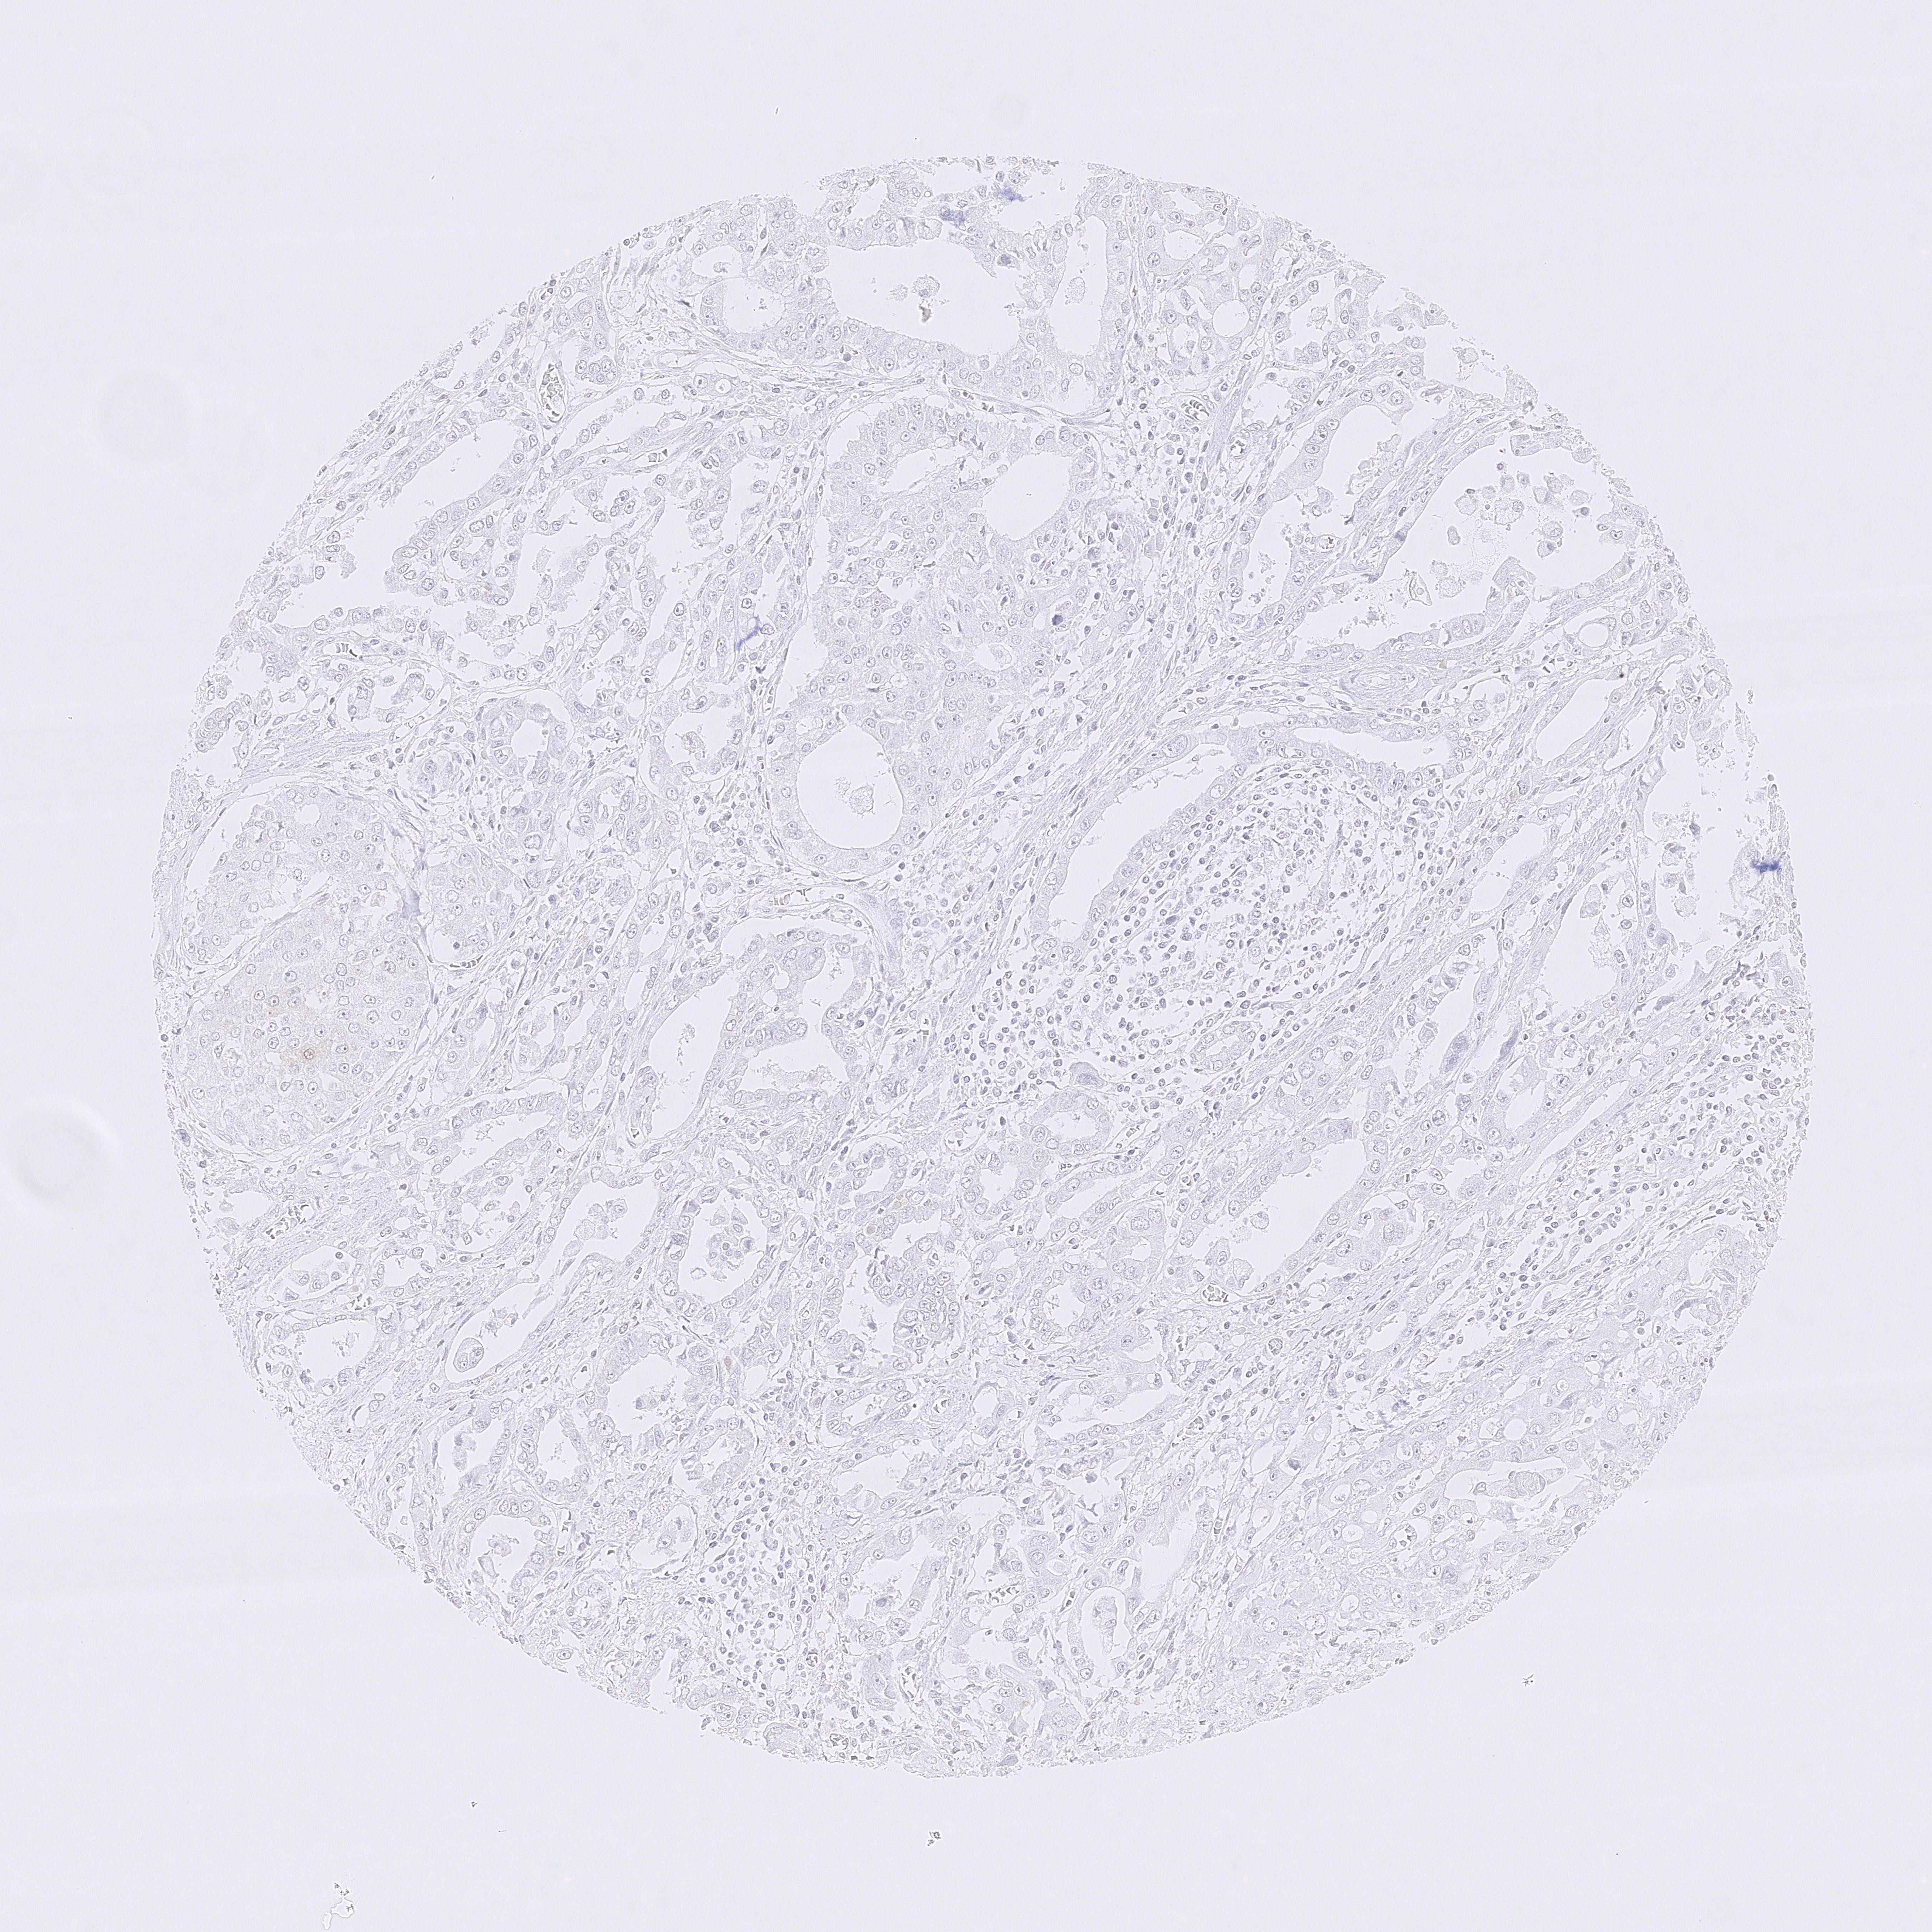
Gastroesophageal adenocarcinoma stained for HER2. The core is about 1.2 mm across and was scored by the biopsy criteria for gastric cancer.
HER2 score: 0
Interpretation: negative